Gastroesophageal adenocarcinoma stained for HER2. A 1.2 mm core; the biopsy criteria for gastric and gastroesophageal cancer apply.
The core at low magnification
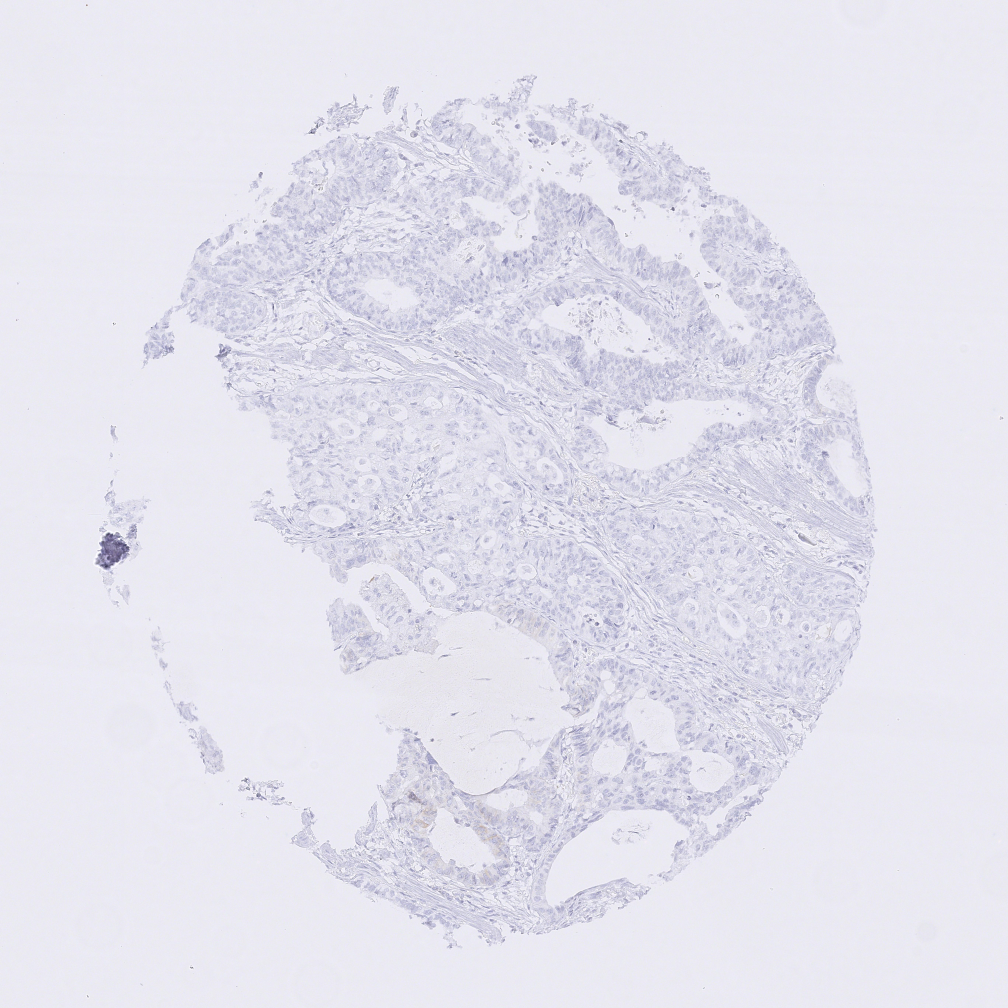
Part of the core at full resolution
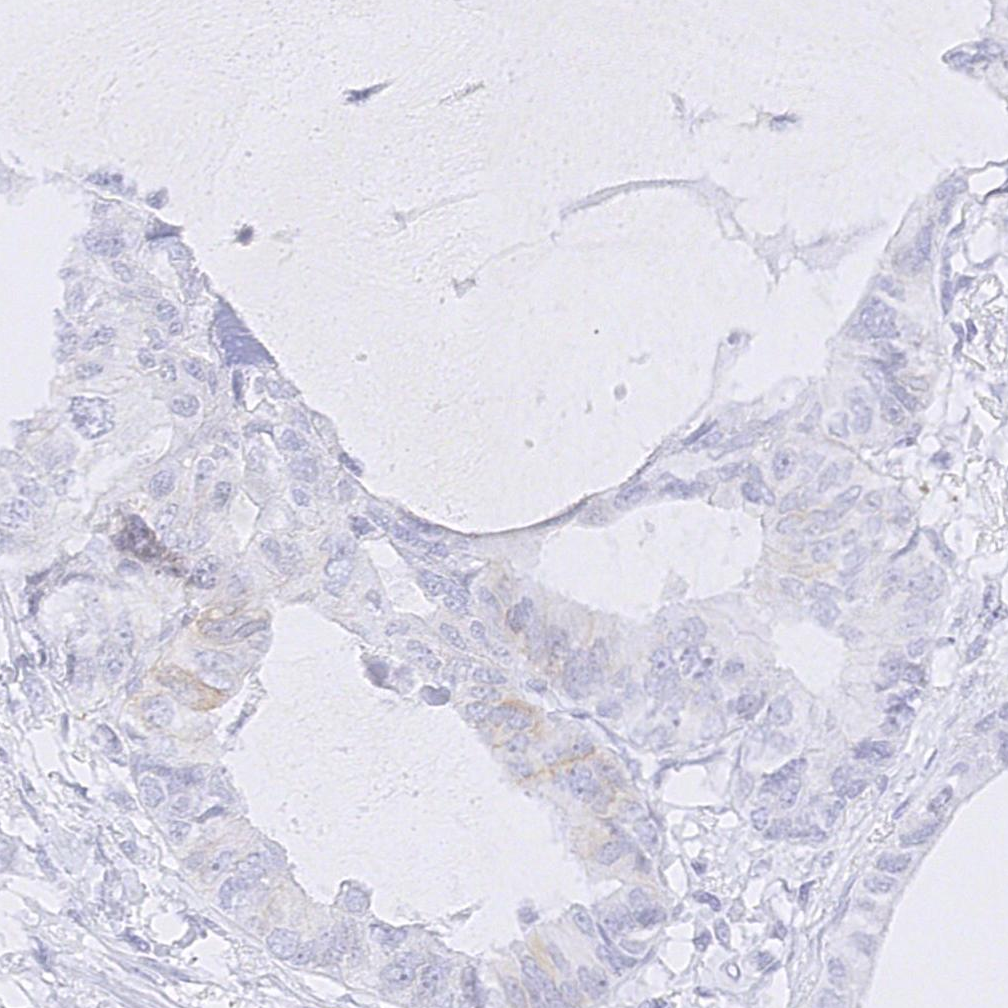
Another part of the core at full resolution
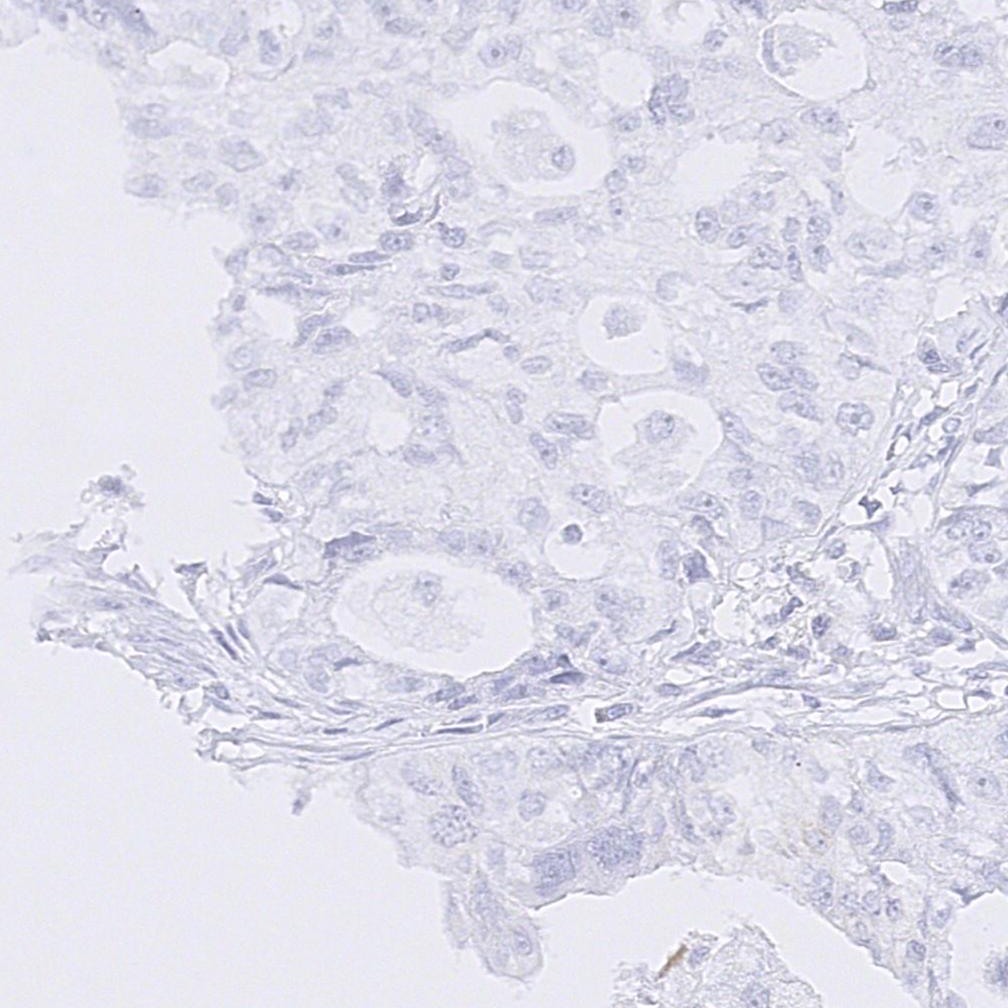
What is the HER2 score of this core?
Score 0, which is negative.